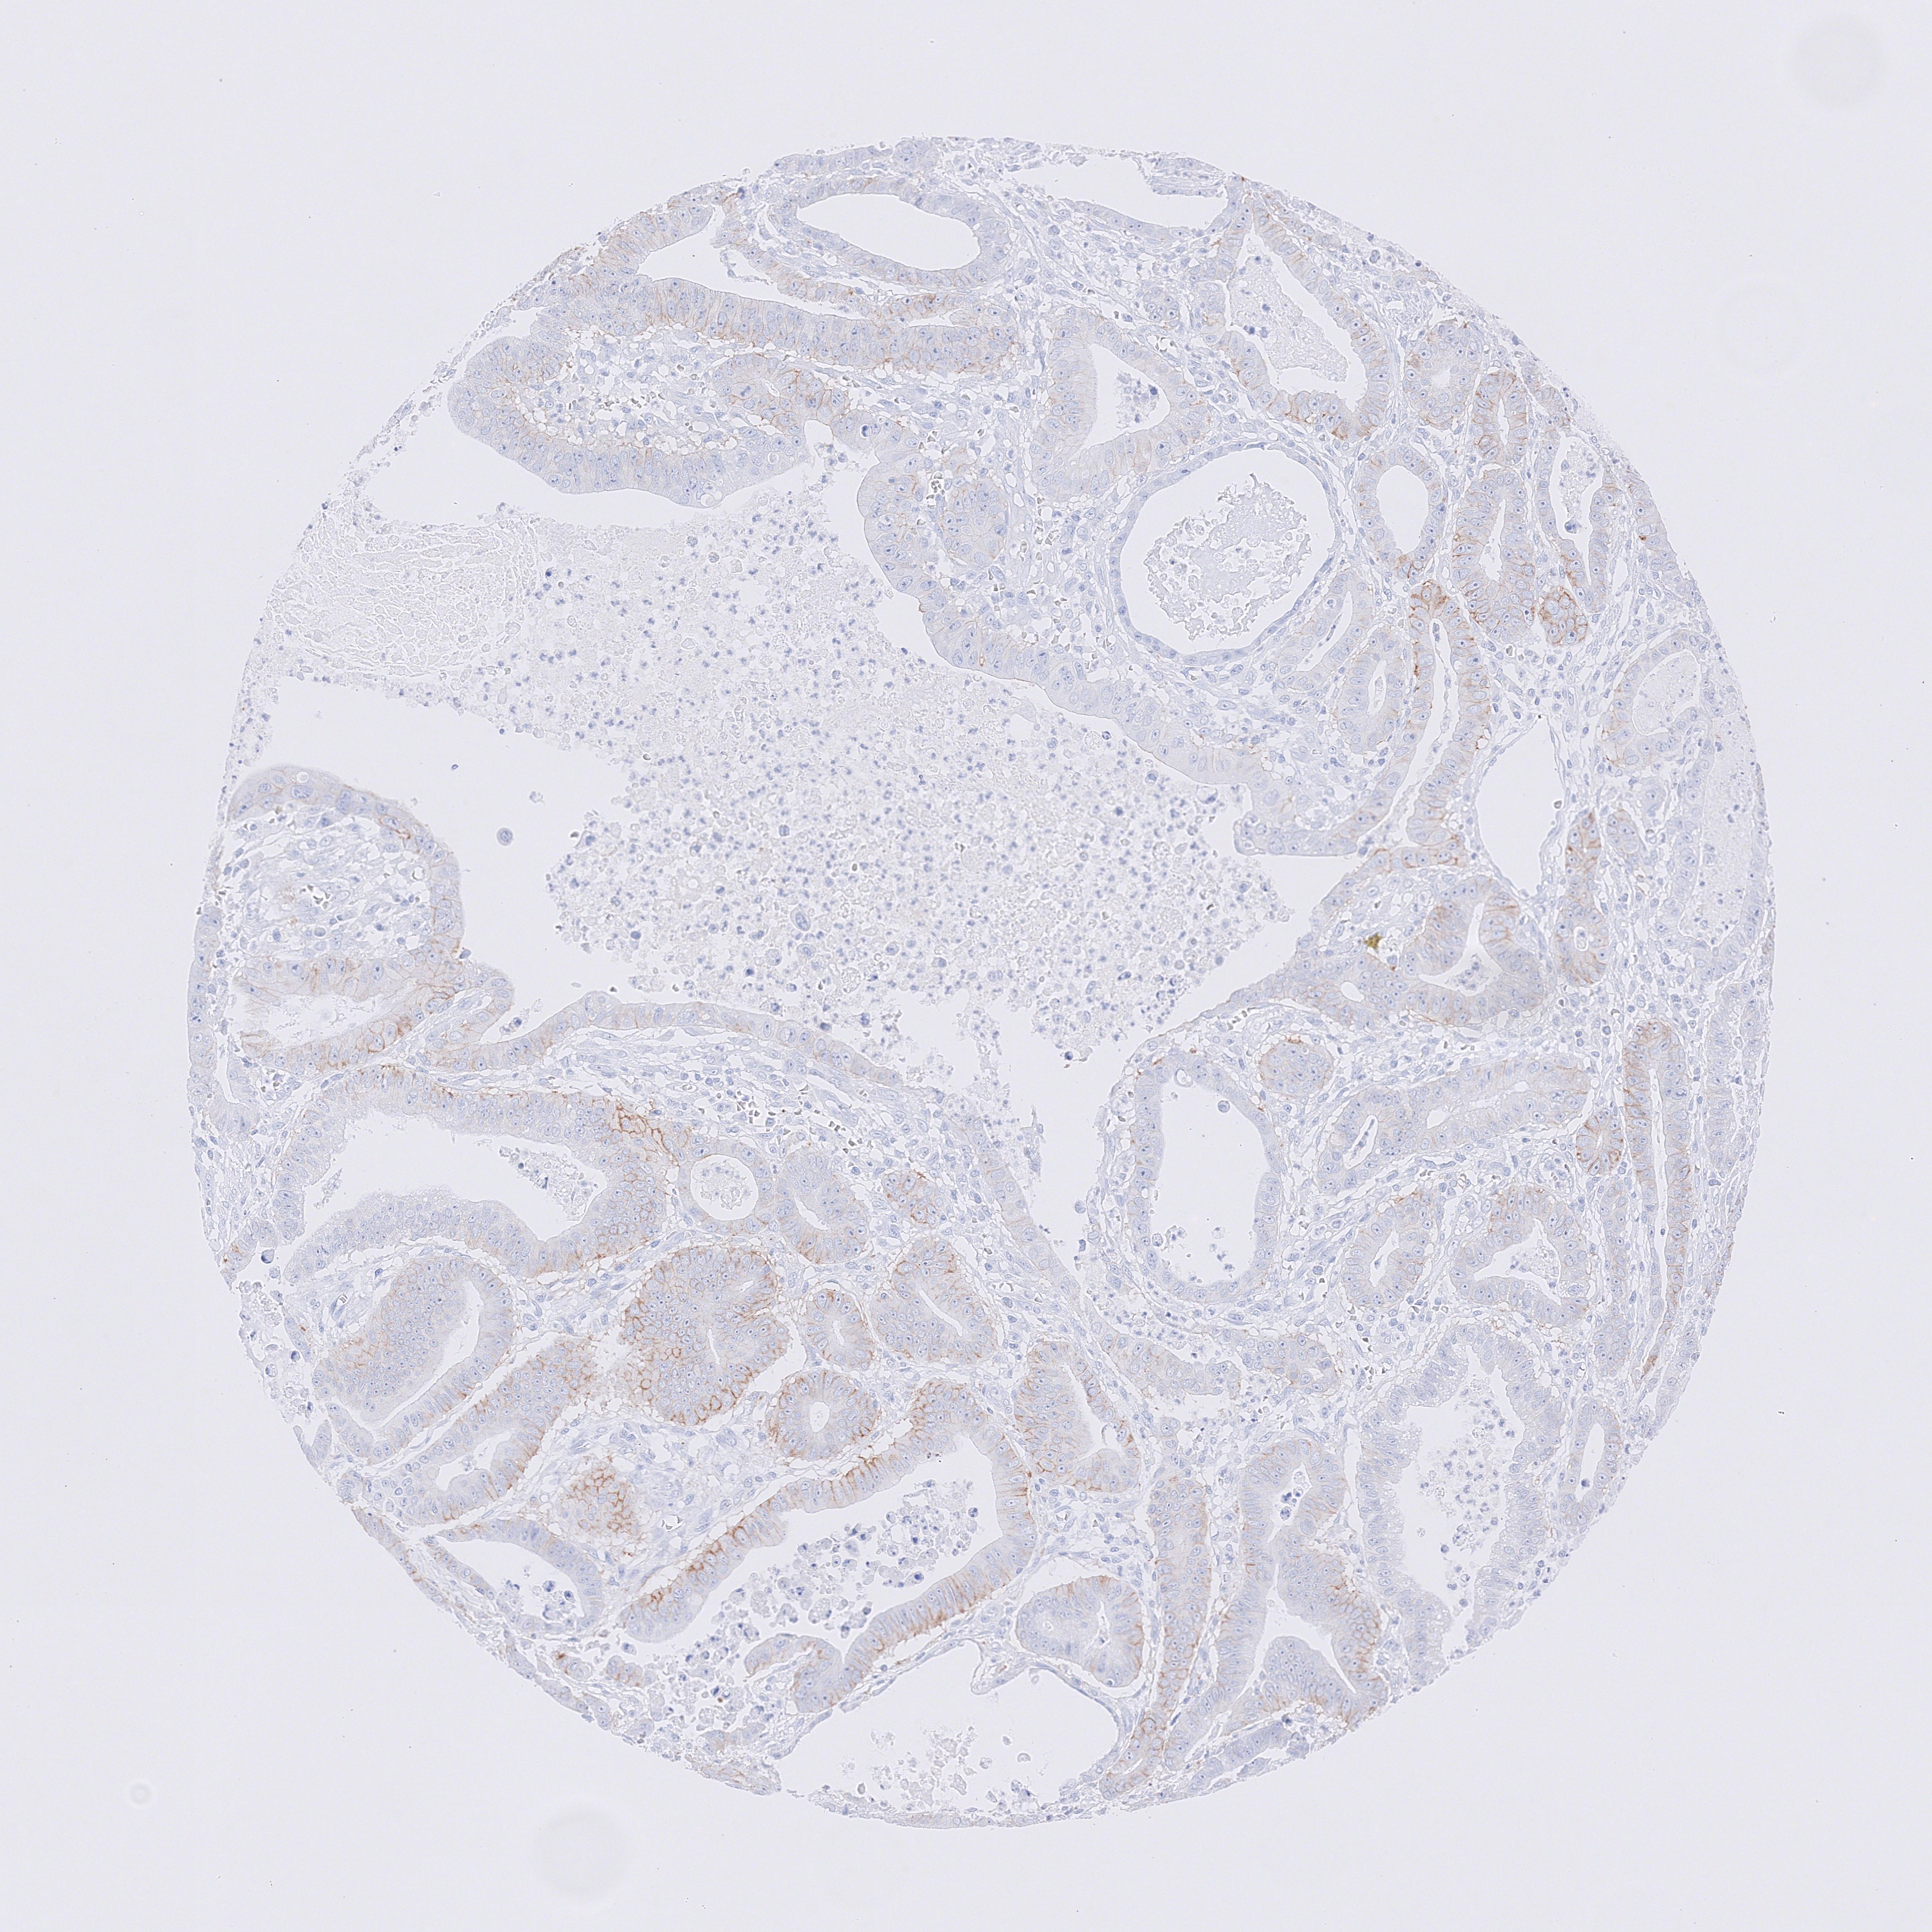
HER2 IHC on a tissue microarray spot of gastroesophageal adenocarcinoma.
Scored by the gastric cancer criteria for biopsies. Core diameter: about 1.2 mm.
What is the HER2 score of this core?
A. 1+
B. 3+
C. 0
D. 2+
D. 2+
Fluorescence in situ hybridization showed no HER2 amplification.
The final HER2 status is negative.